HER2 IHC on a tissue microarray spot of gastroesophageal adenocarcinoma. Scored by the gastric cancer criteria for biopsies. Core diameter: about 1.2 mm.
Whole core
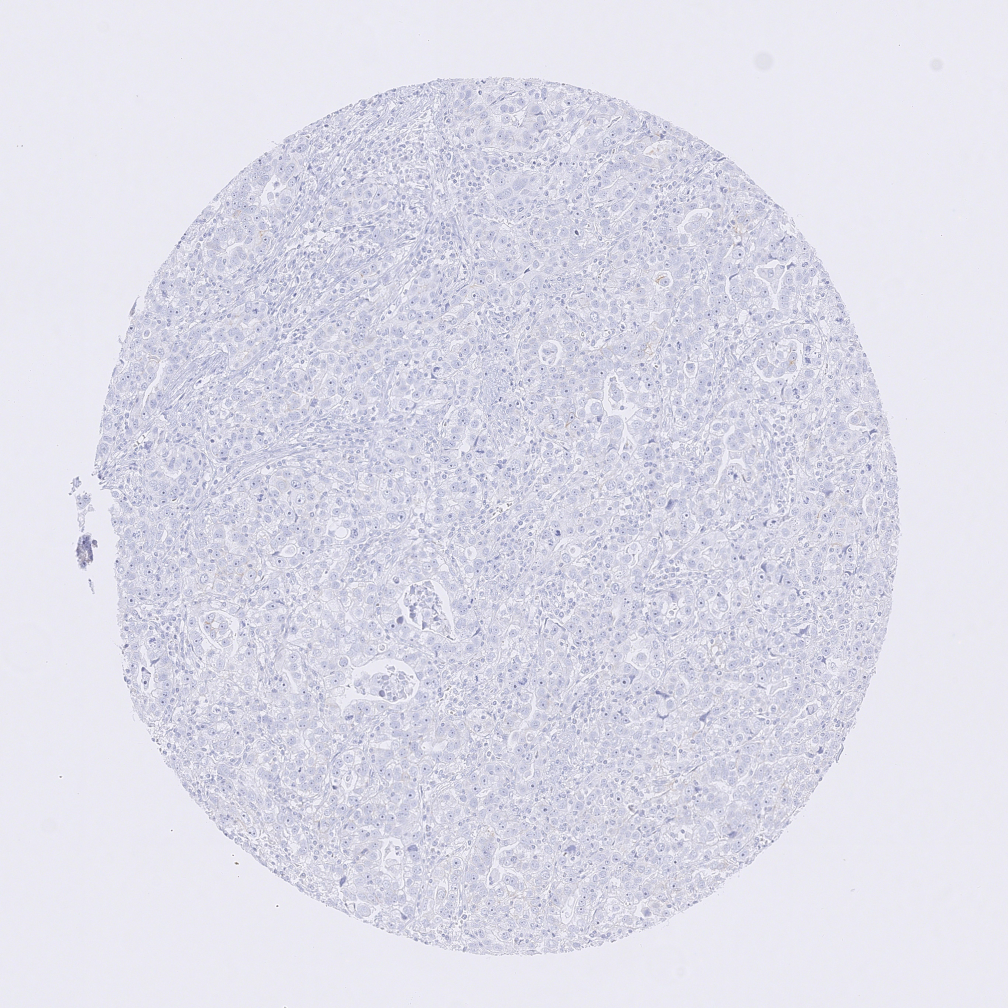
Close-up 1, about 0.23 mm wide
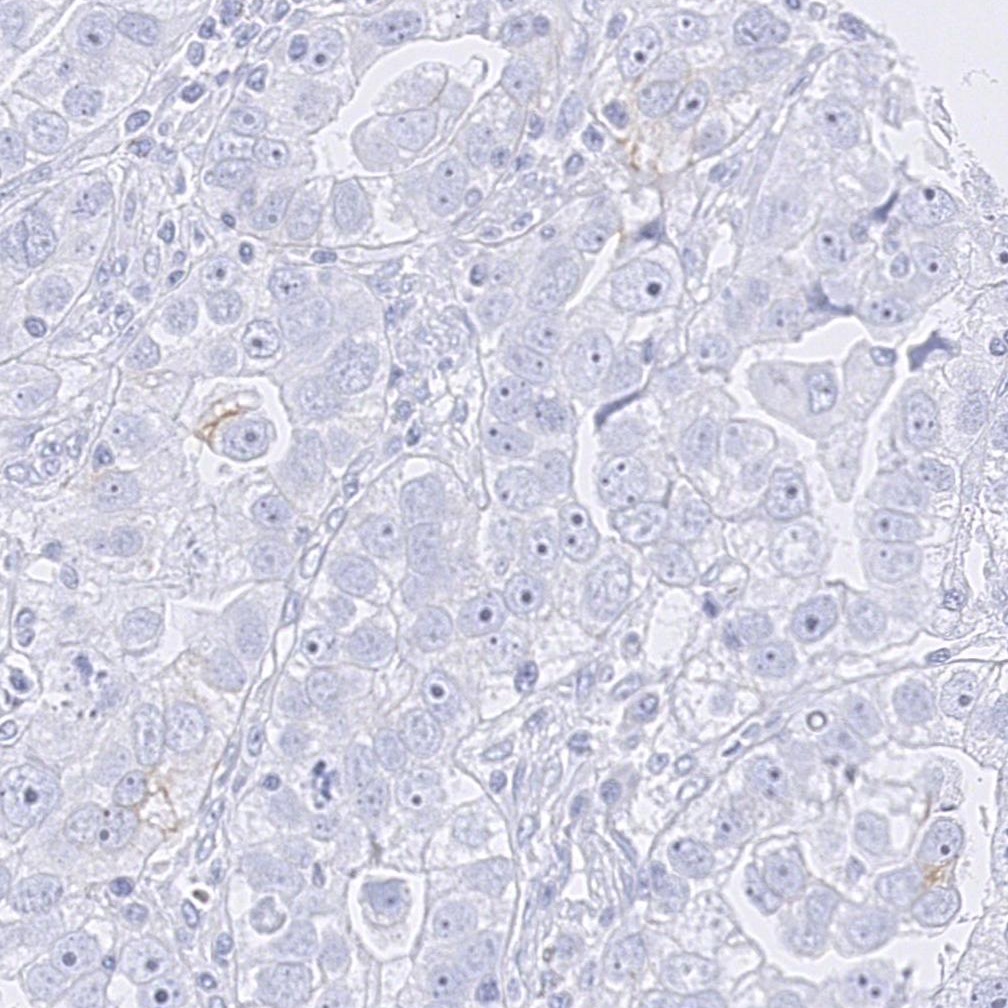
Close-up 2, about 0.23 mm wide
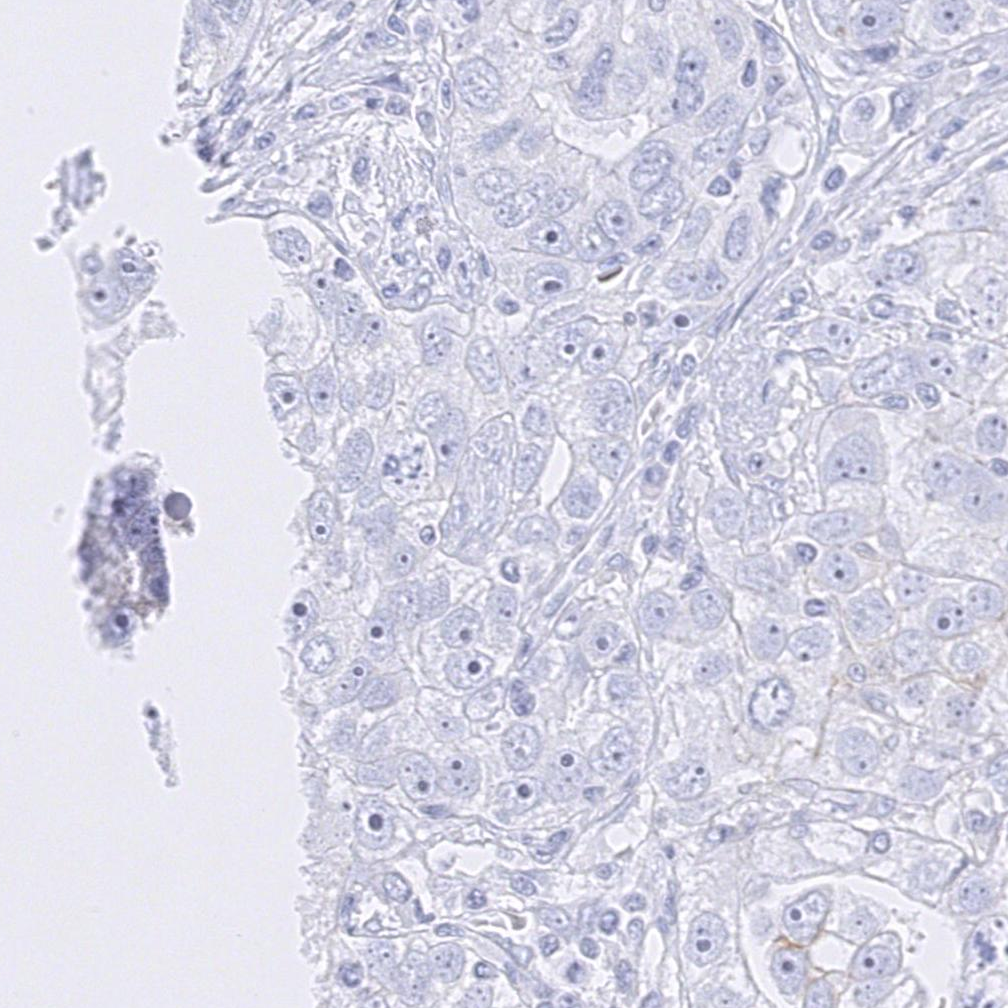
HER2 score: 0
Interpretation: negative